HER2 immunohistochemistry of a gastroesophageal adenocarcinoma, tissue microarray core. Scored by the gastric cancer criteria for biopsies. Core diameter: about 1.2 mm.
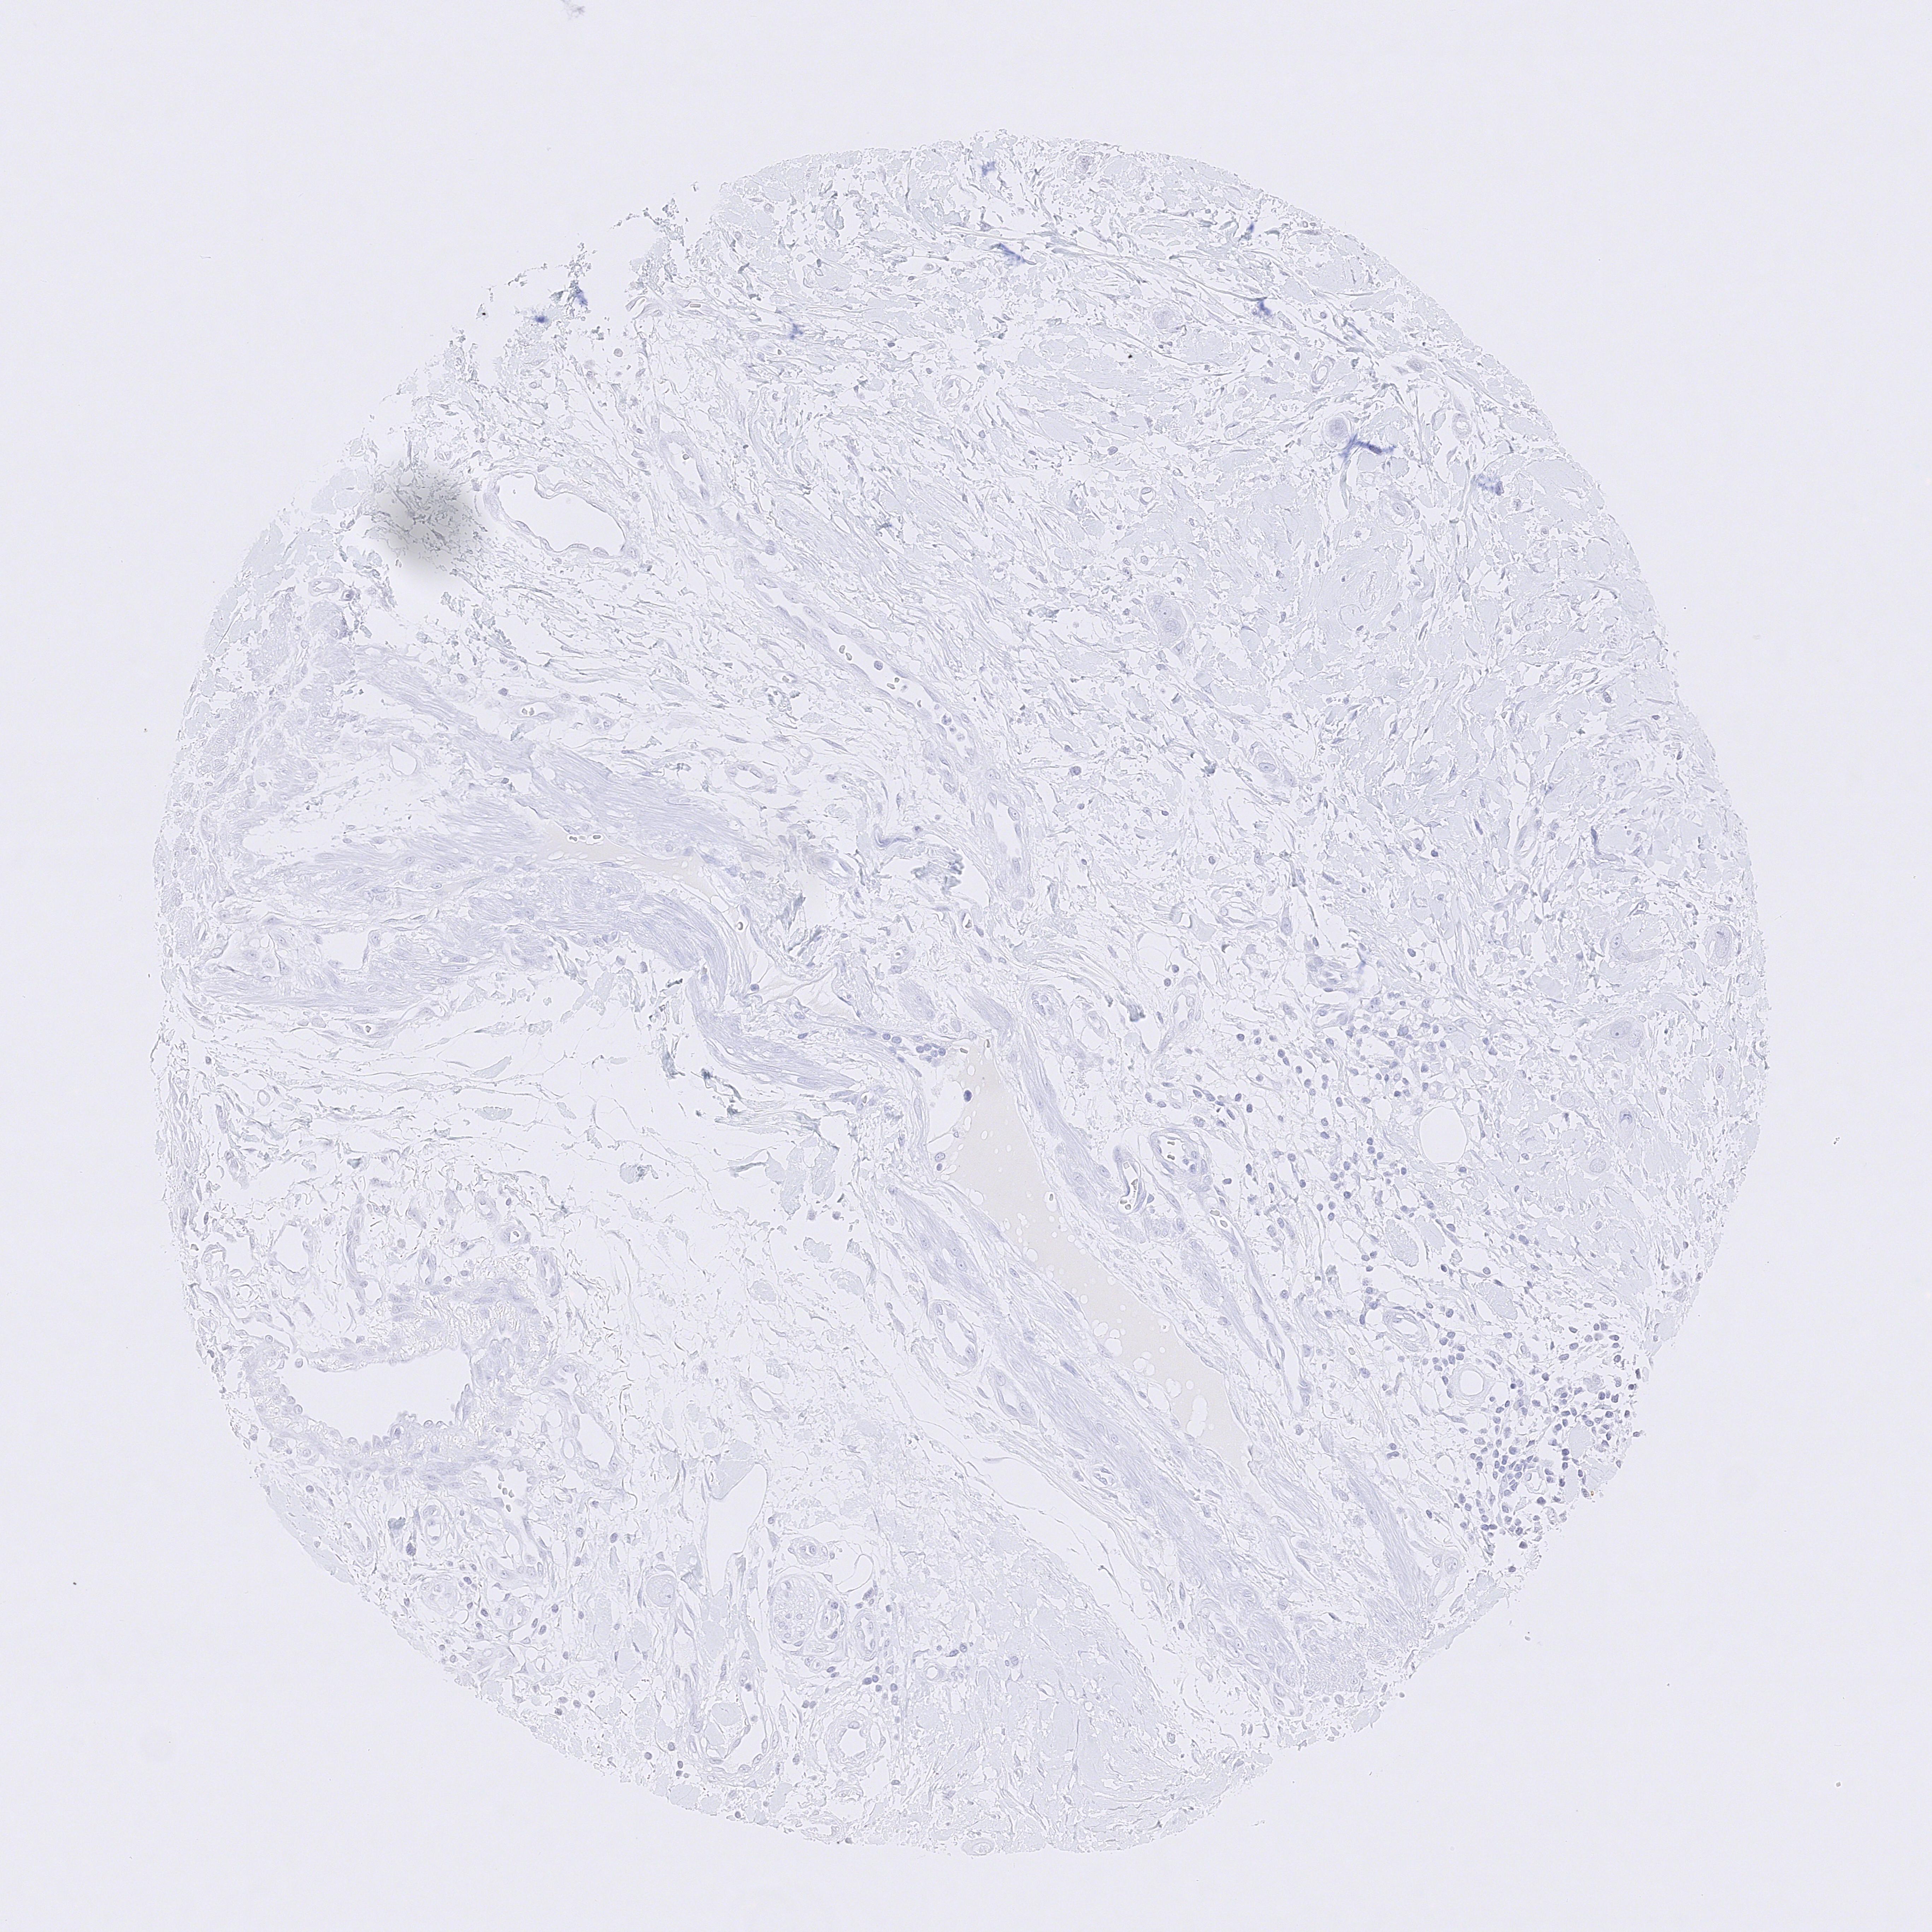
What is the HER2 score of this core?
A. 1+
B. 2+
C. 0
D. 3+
C. 0